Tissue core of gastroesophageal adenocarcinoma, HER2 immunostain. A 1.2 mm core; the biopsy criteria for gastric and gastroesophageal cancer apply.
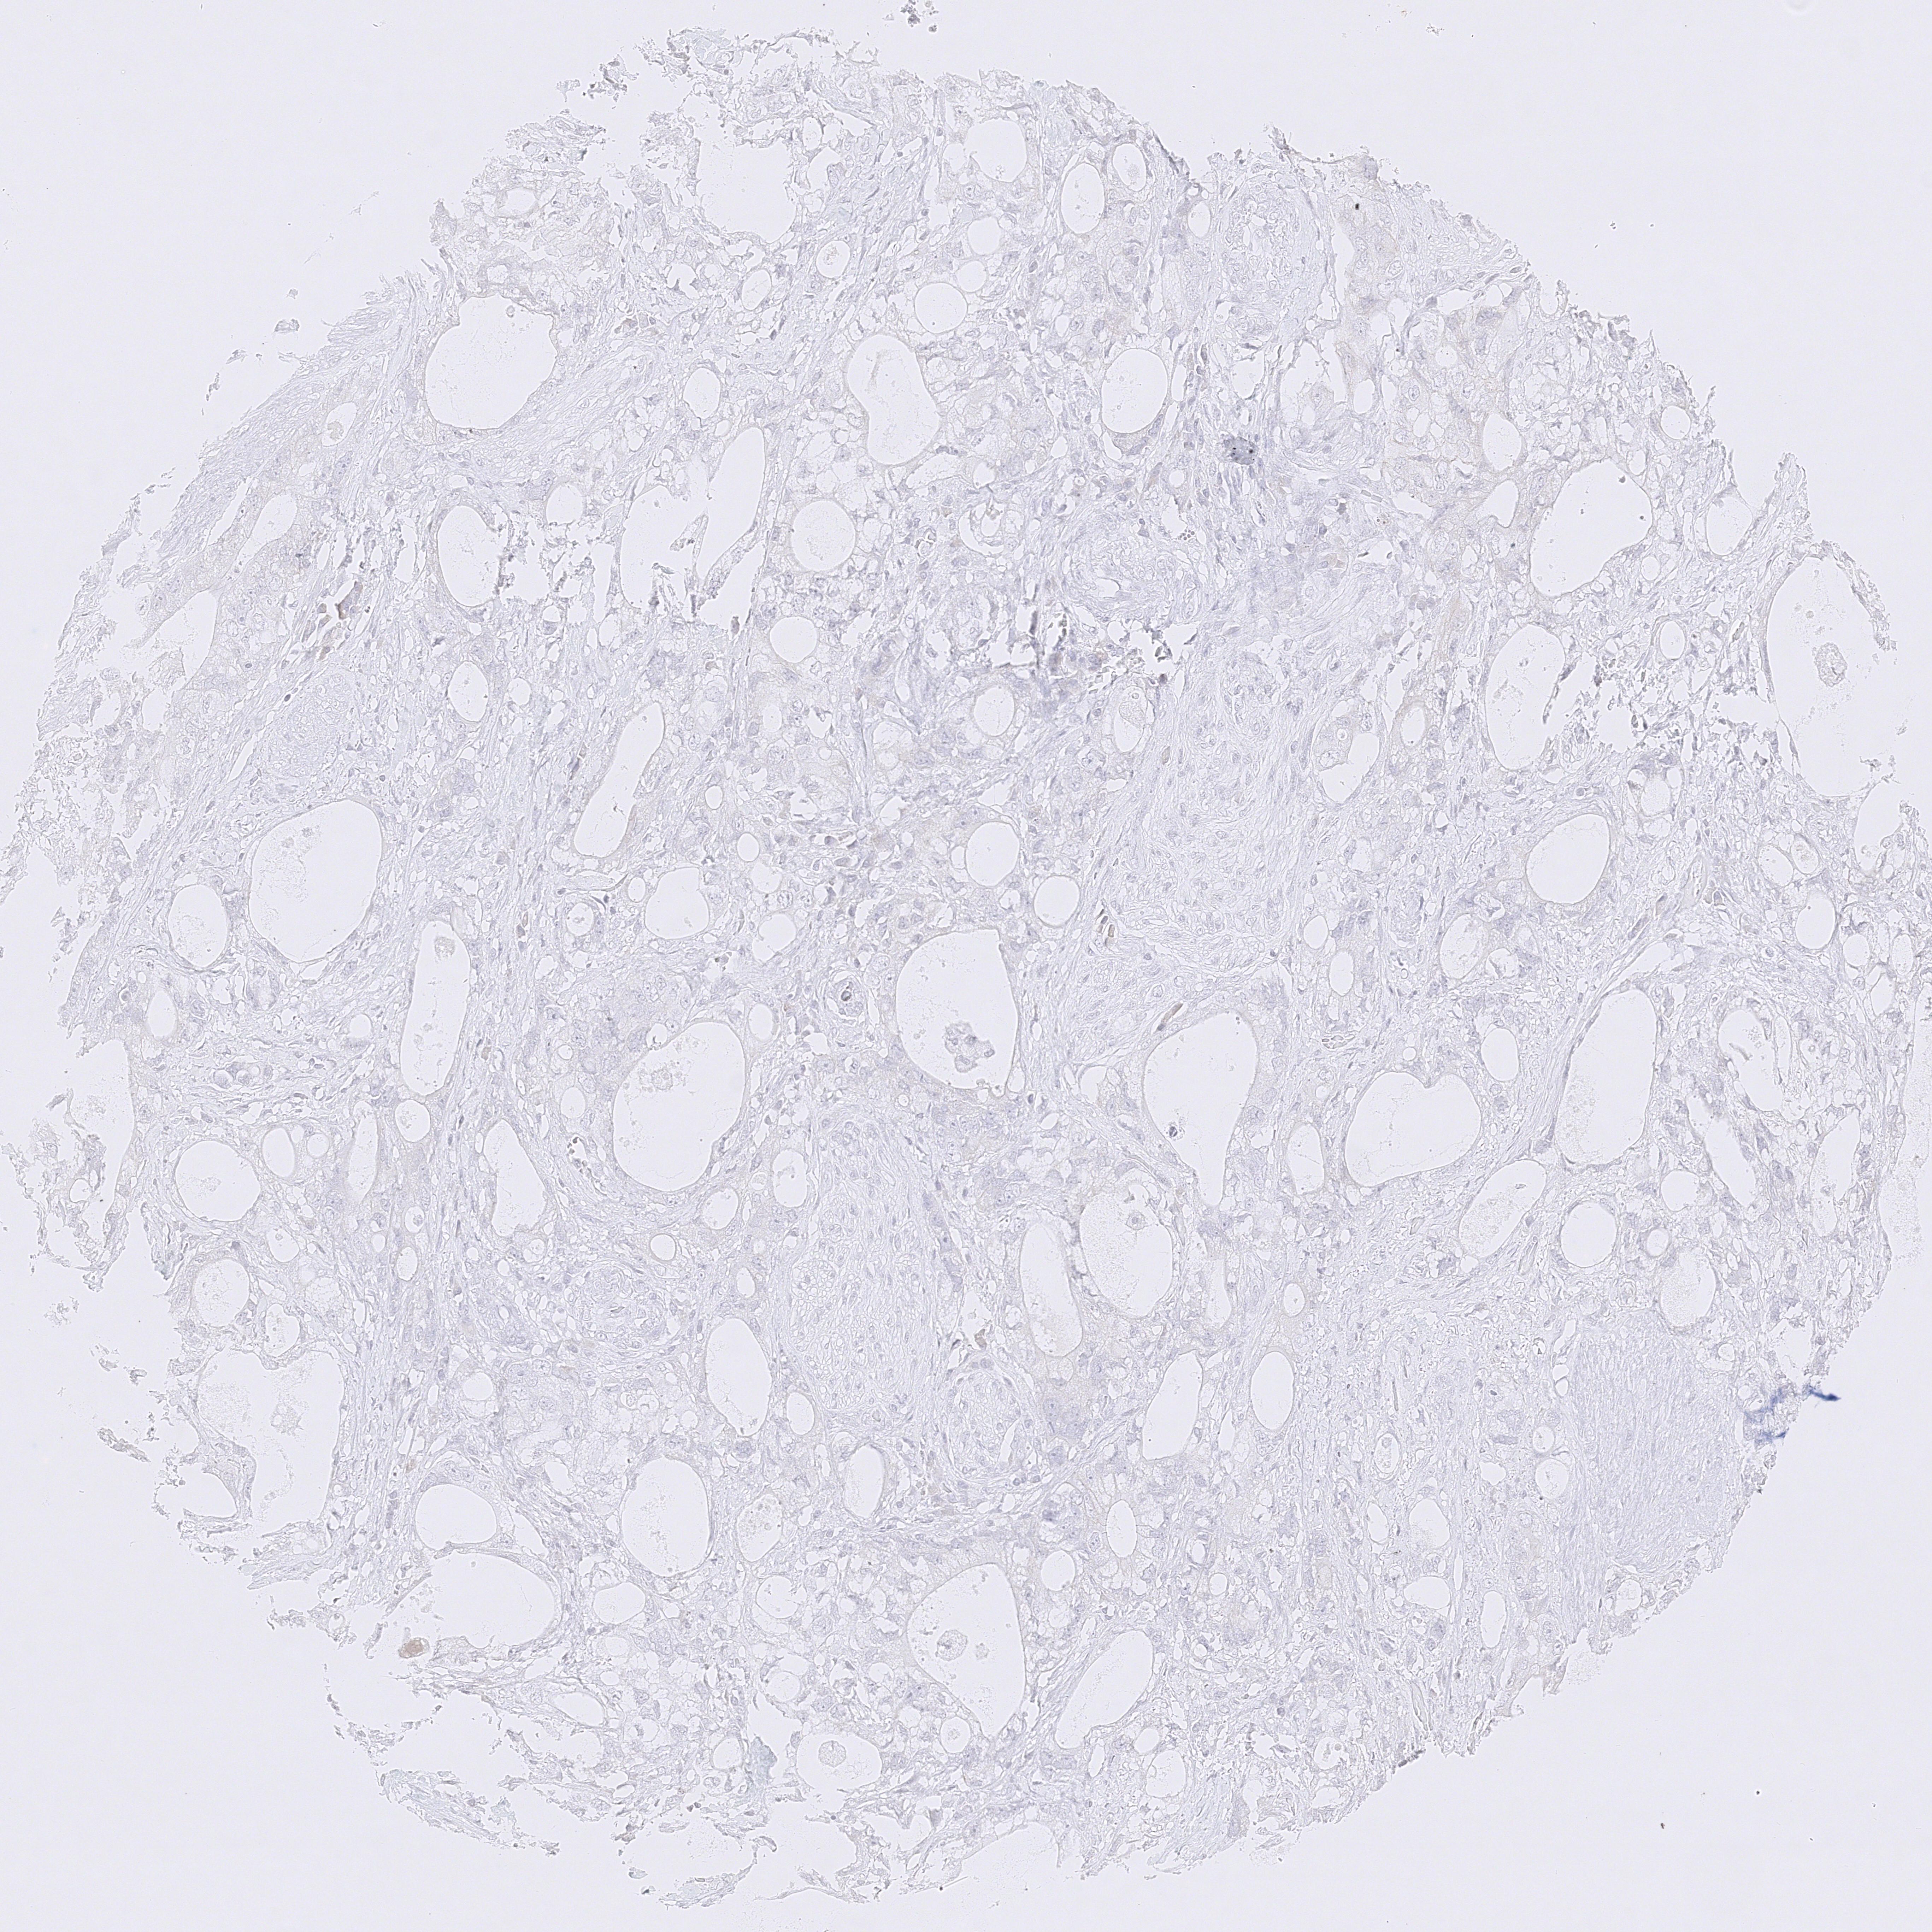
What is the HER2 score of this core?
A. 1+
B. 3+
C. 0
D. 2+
C. 0